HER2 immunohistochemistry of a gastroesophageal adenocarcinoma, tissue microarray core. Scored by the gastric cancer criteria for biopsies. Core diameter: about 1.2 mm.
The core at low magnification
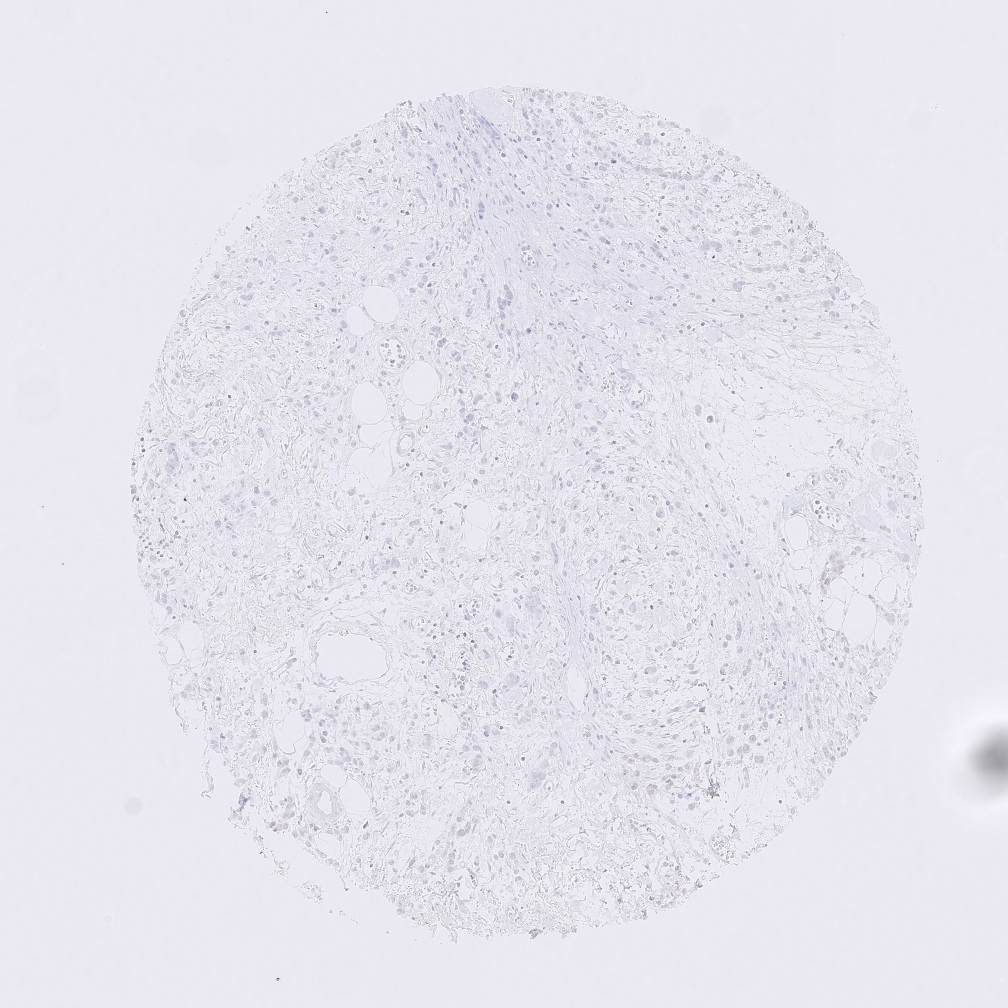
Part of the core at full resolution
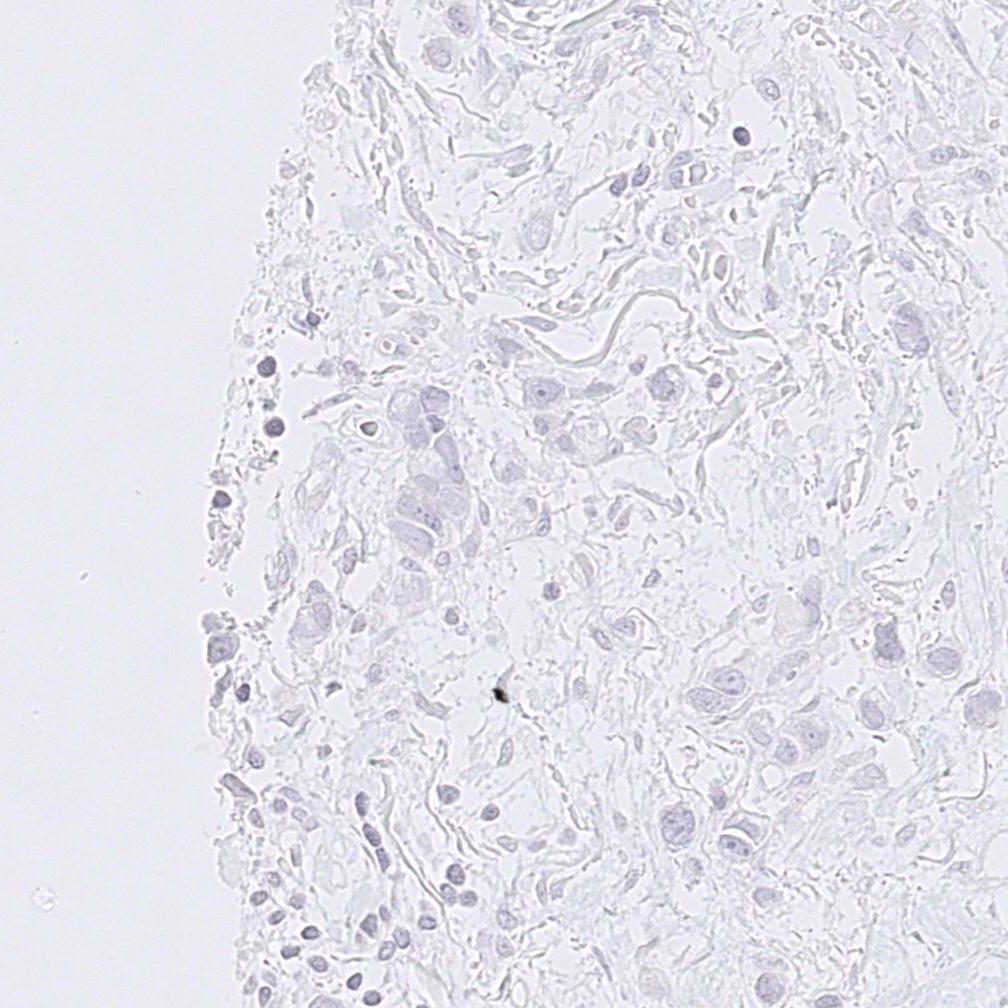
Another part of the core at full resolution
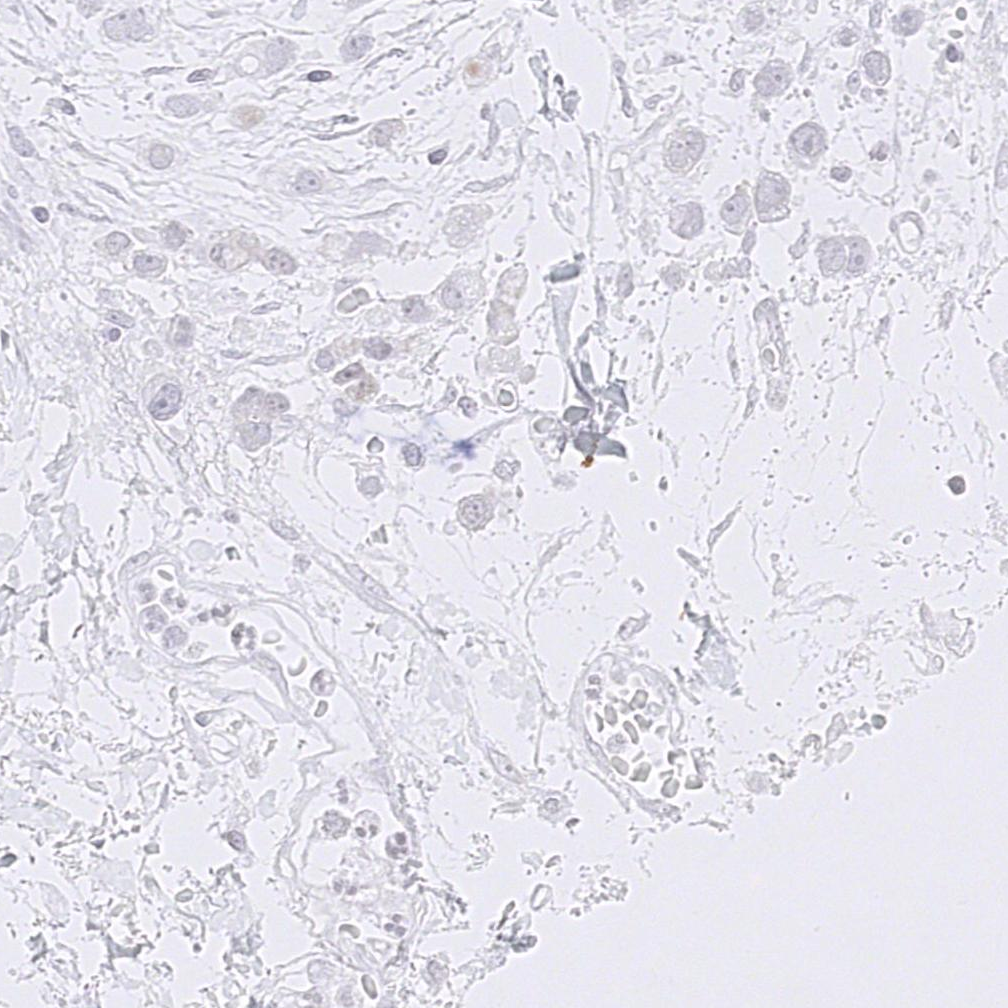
HER2 IHC score 0, negative.